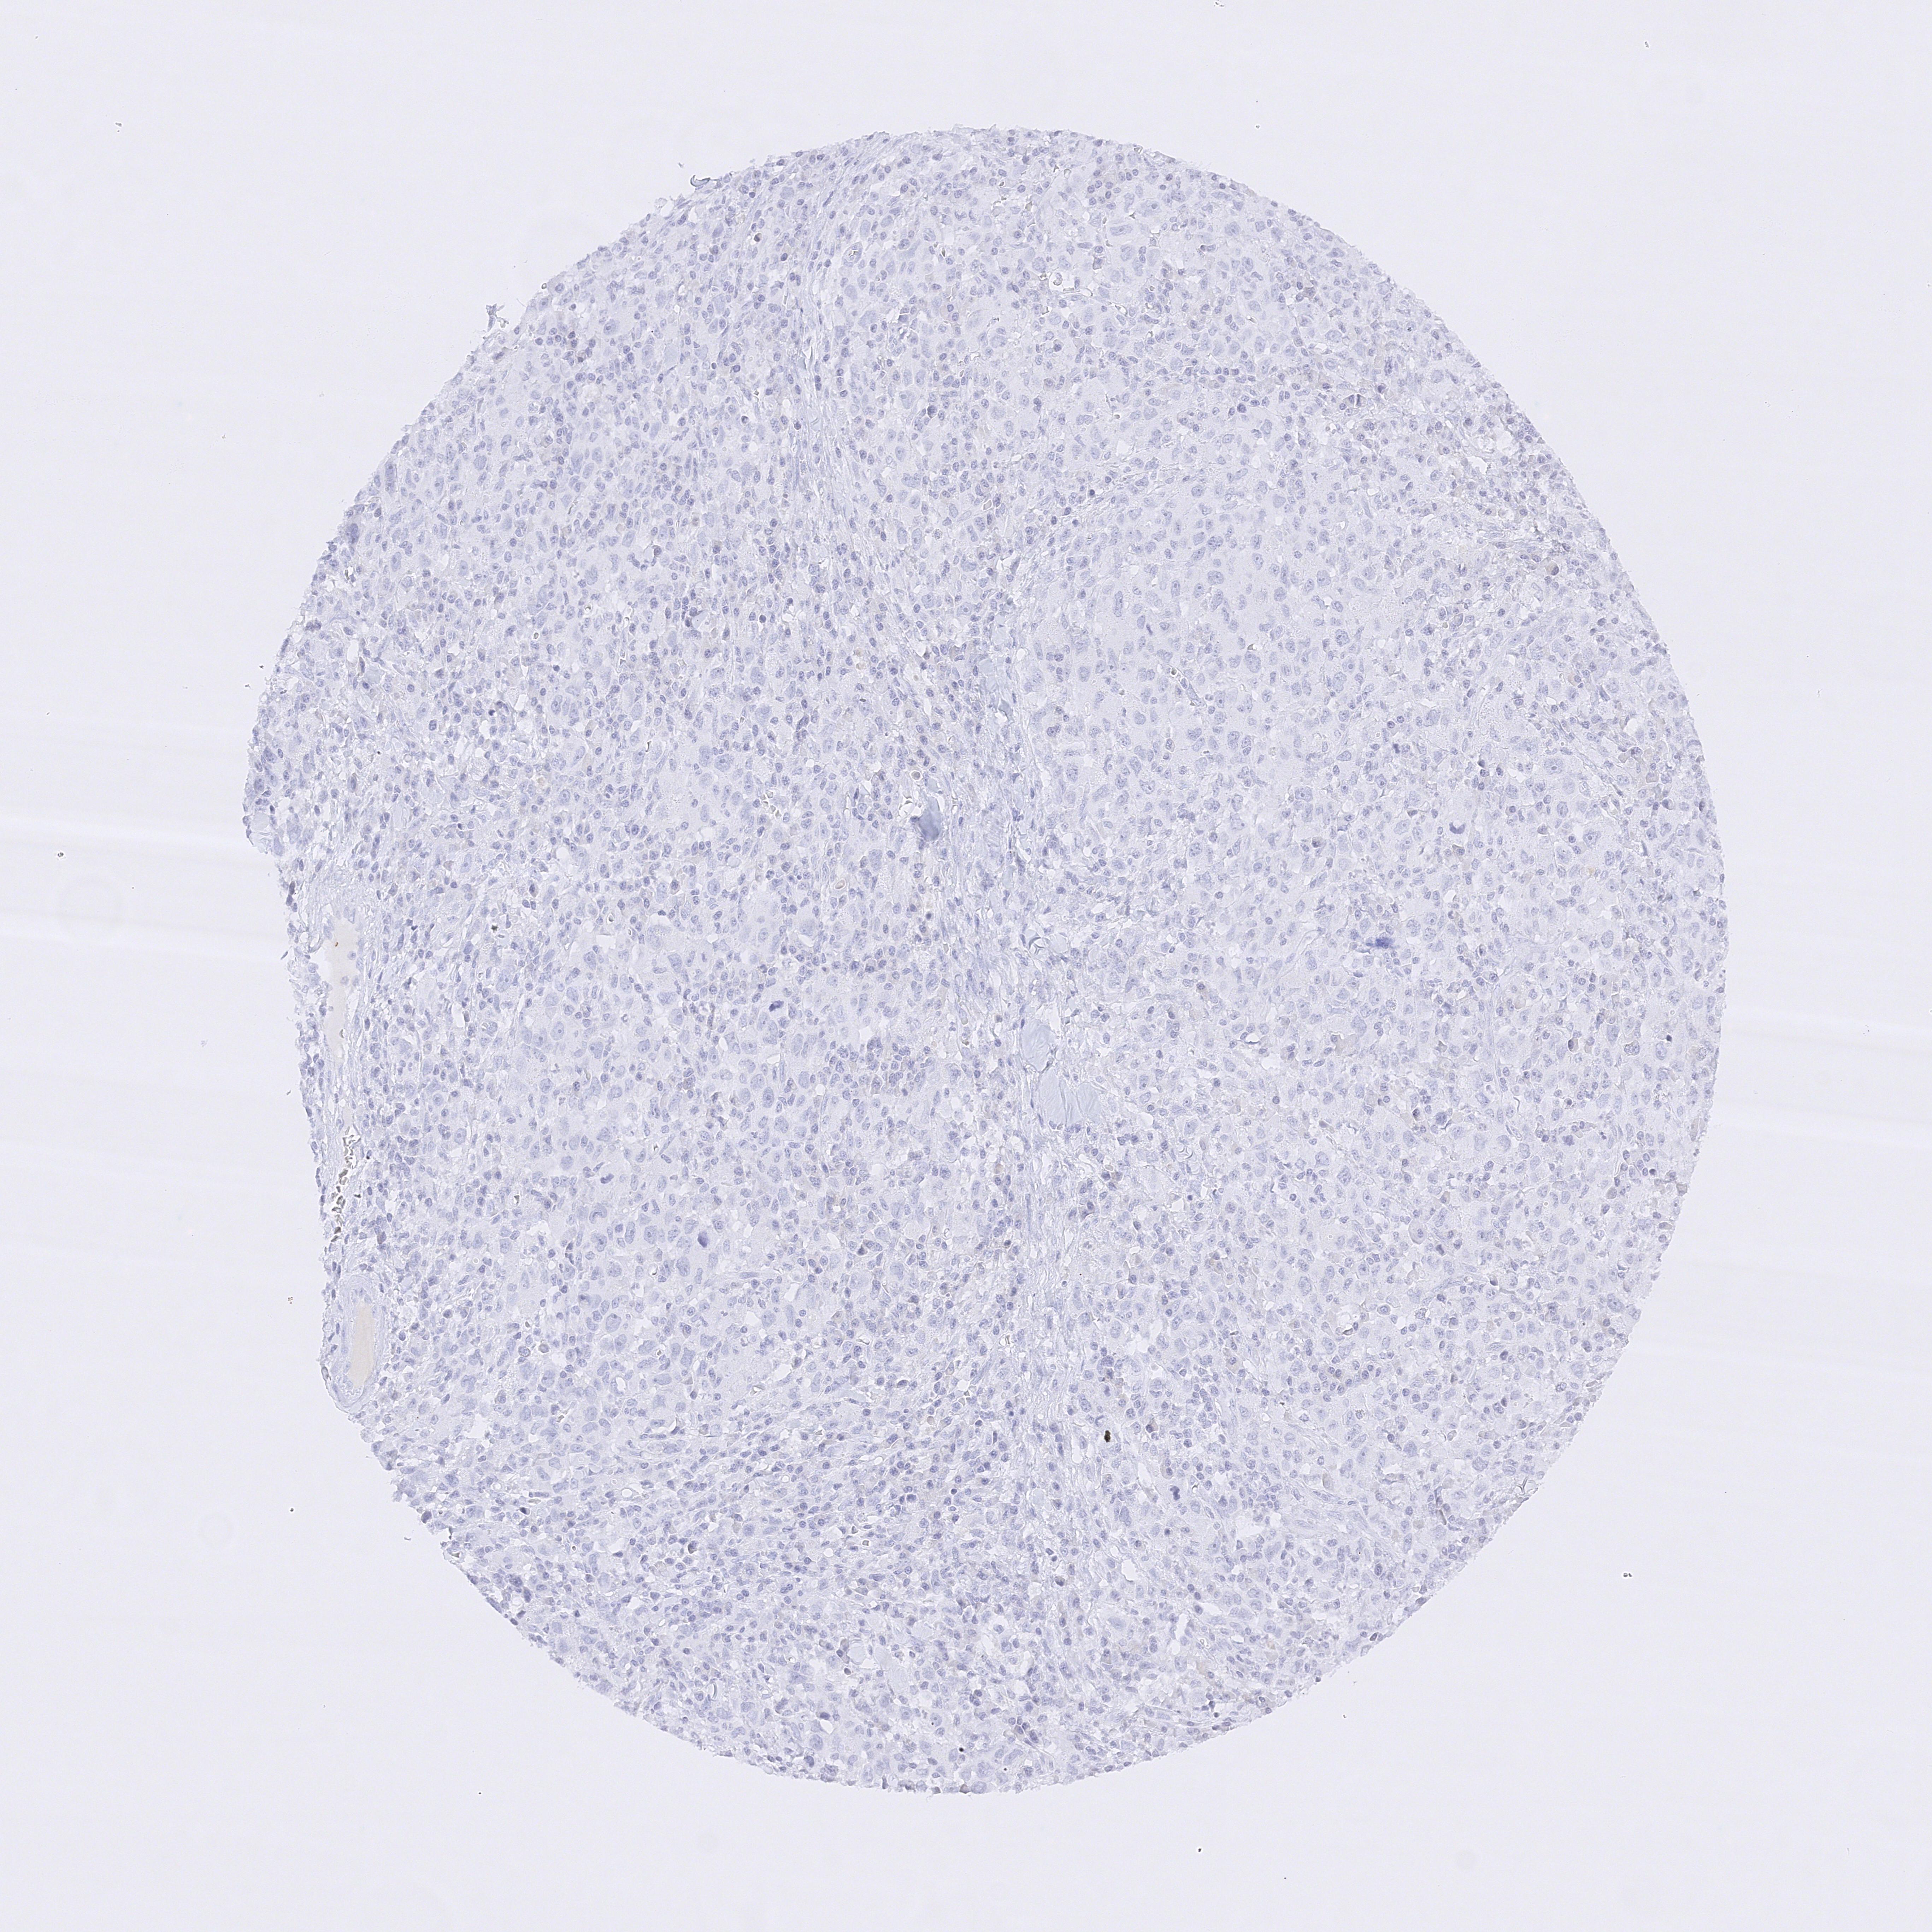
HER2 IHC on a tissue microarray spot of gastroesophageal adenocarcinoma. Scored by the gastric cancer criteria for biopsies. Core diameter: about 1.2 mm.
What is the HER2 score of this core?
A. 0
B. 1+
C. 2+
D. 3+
A. 0